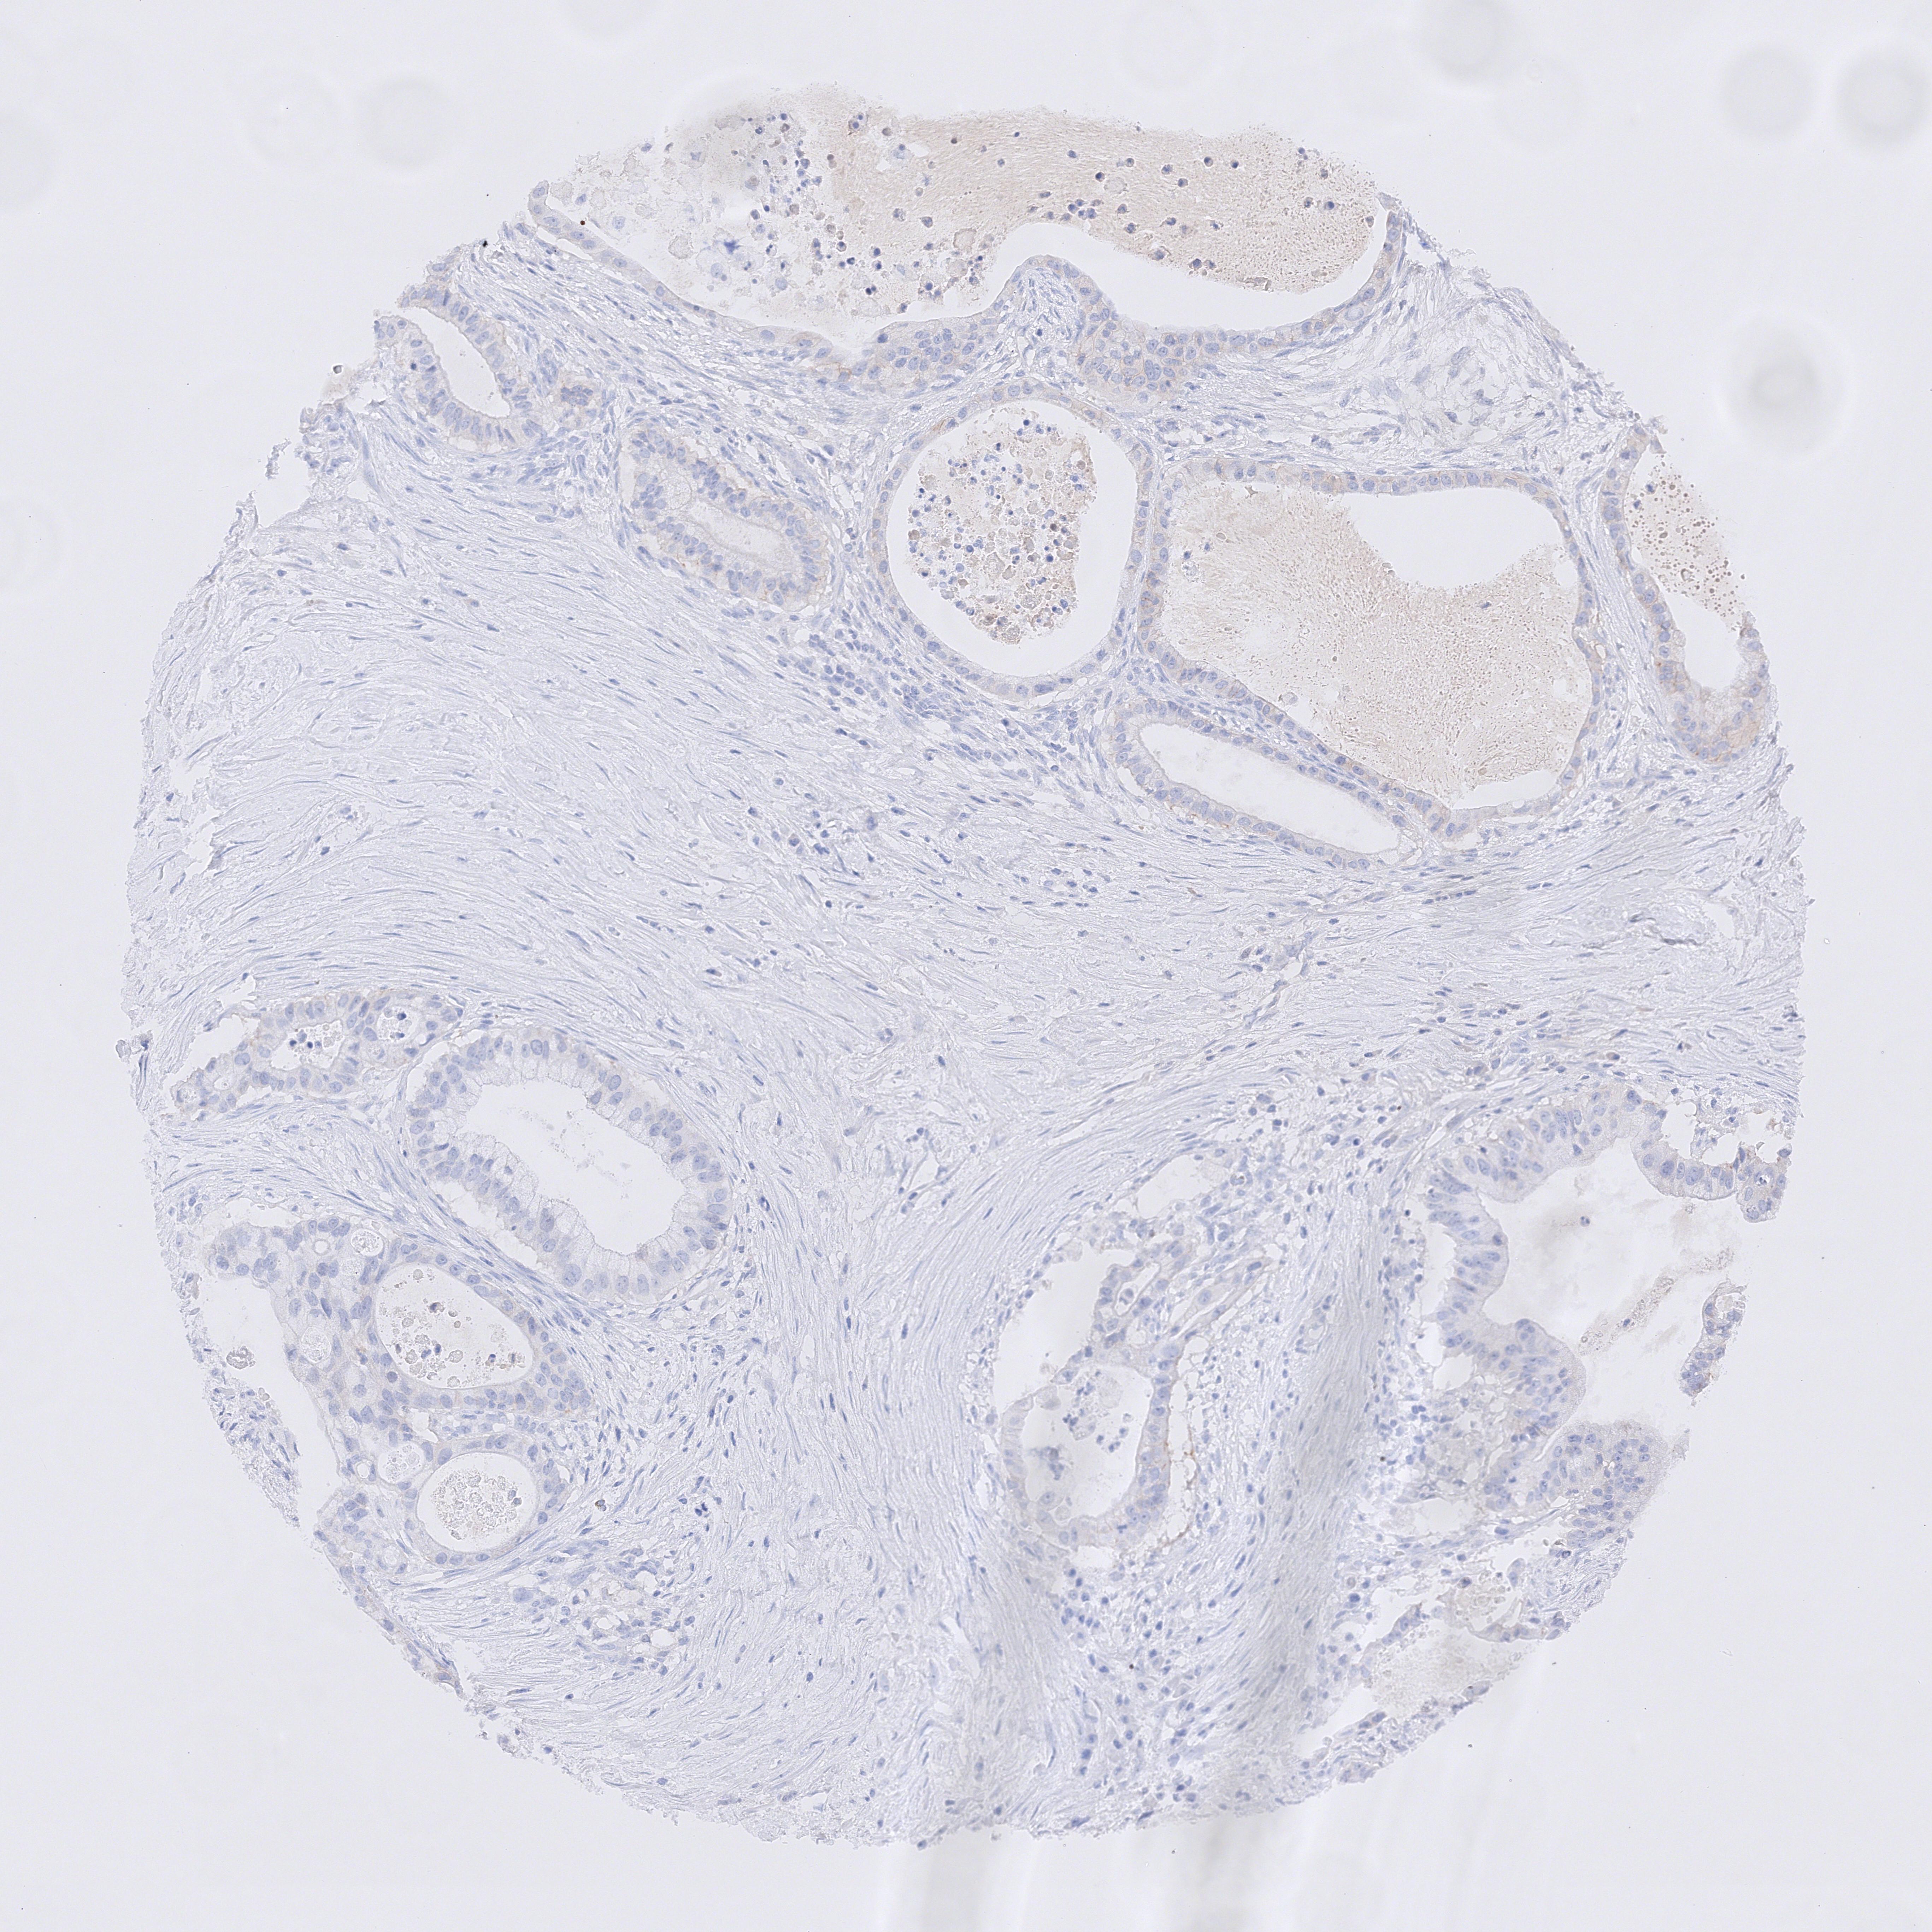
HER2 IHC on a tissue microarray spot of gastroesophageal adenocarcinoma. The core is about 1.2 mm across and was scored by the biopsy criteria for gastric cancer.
HER2 status: negative